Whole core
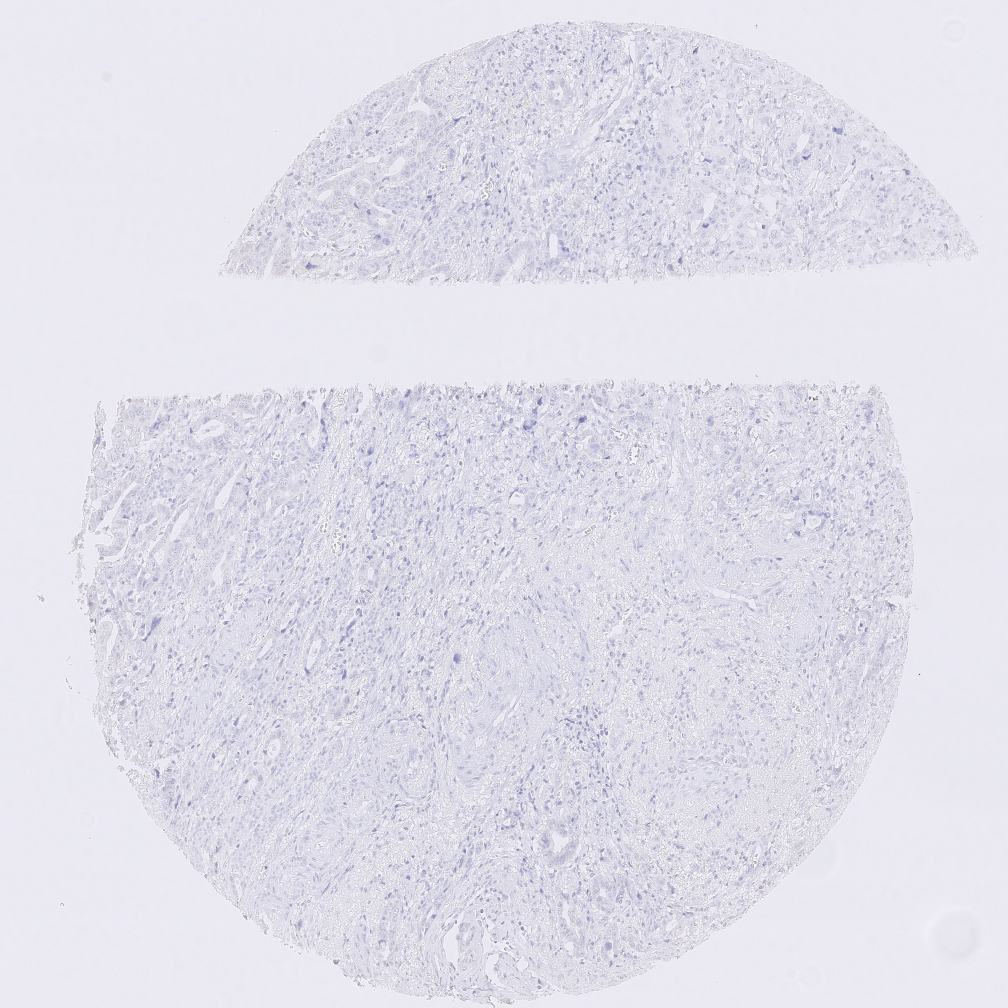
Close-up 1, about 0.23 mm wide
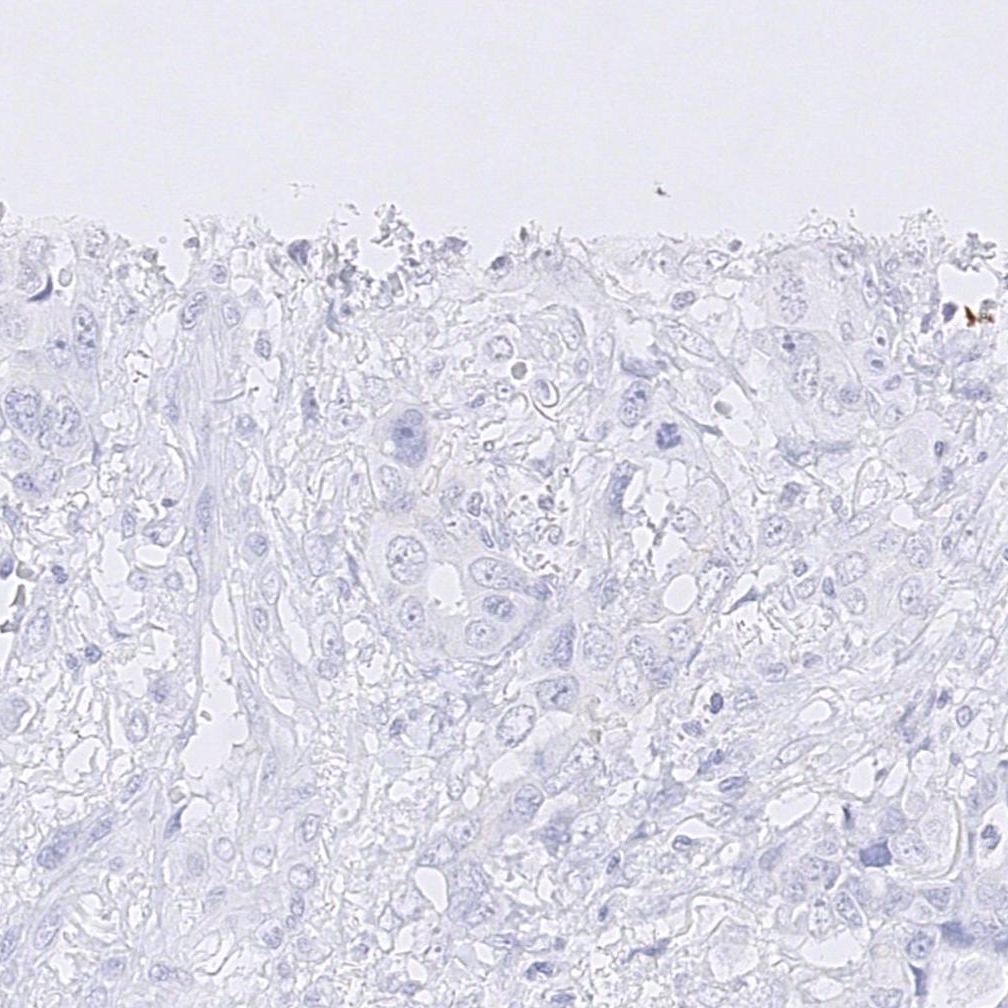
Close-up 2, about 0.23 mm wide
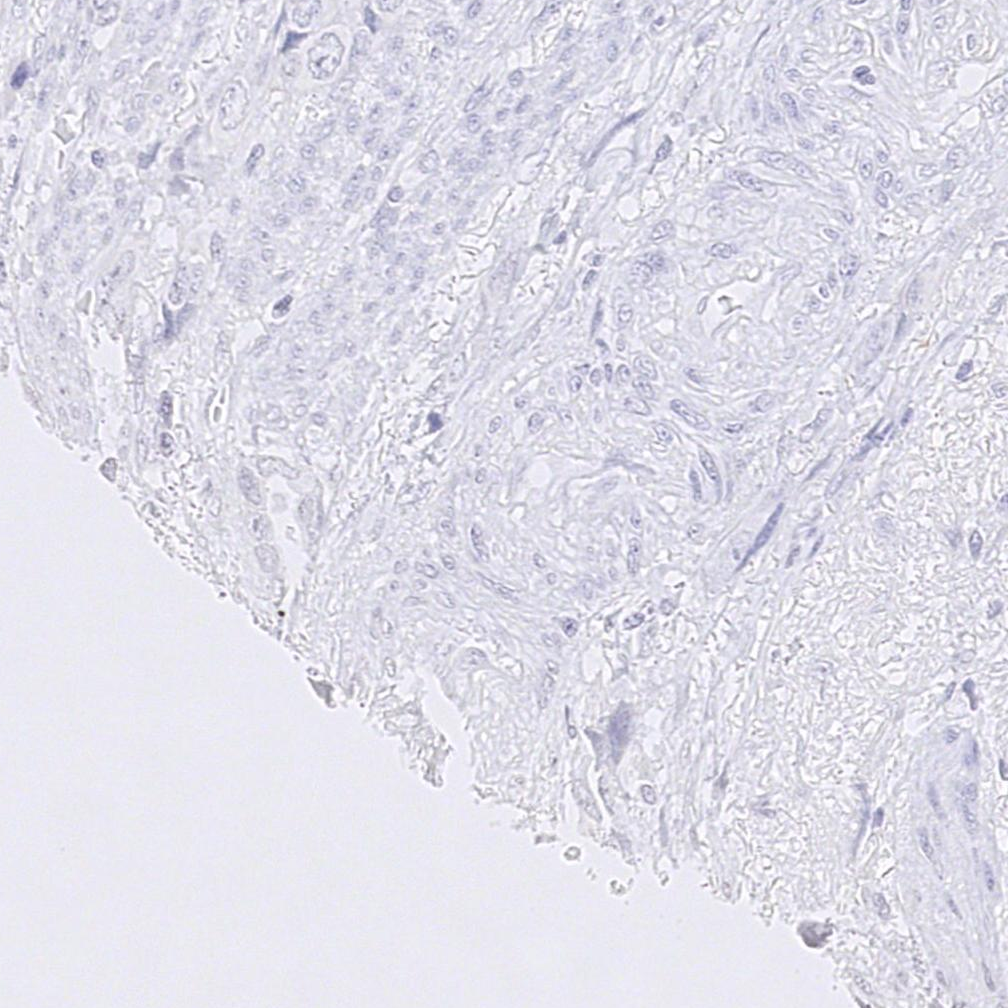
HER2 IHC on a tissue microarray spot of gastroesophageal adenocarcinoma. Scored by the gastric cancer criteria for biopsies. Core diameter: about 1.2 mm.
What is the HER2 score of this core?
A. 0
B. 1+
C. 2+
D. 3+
A. 0